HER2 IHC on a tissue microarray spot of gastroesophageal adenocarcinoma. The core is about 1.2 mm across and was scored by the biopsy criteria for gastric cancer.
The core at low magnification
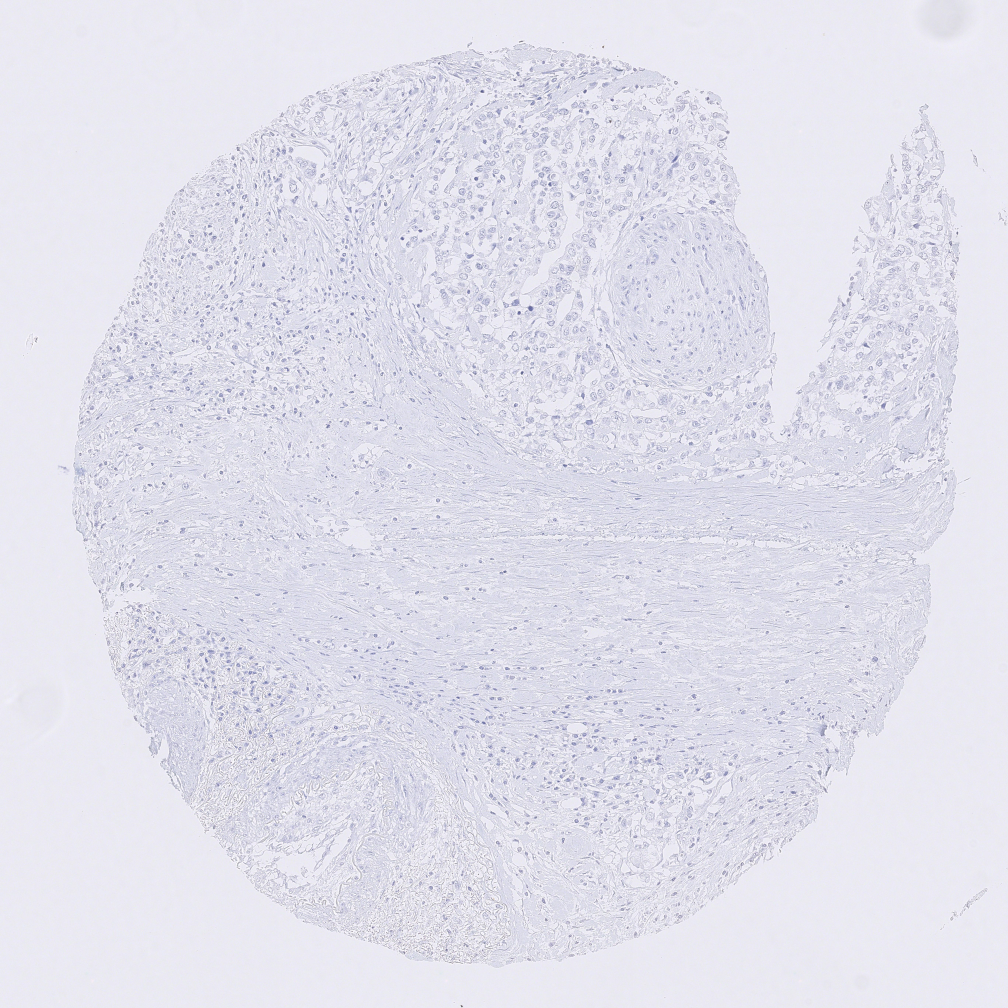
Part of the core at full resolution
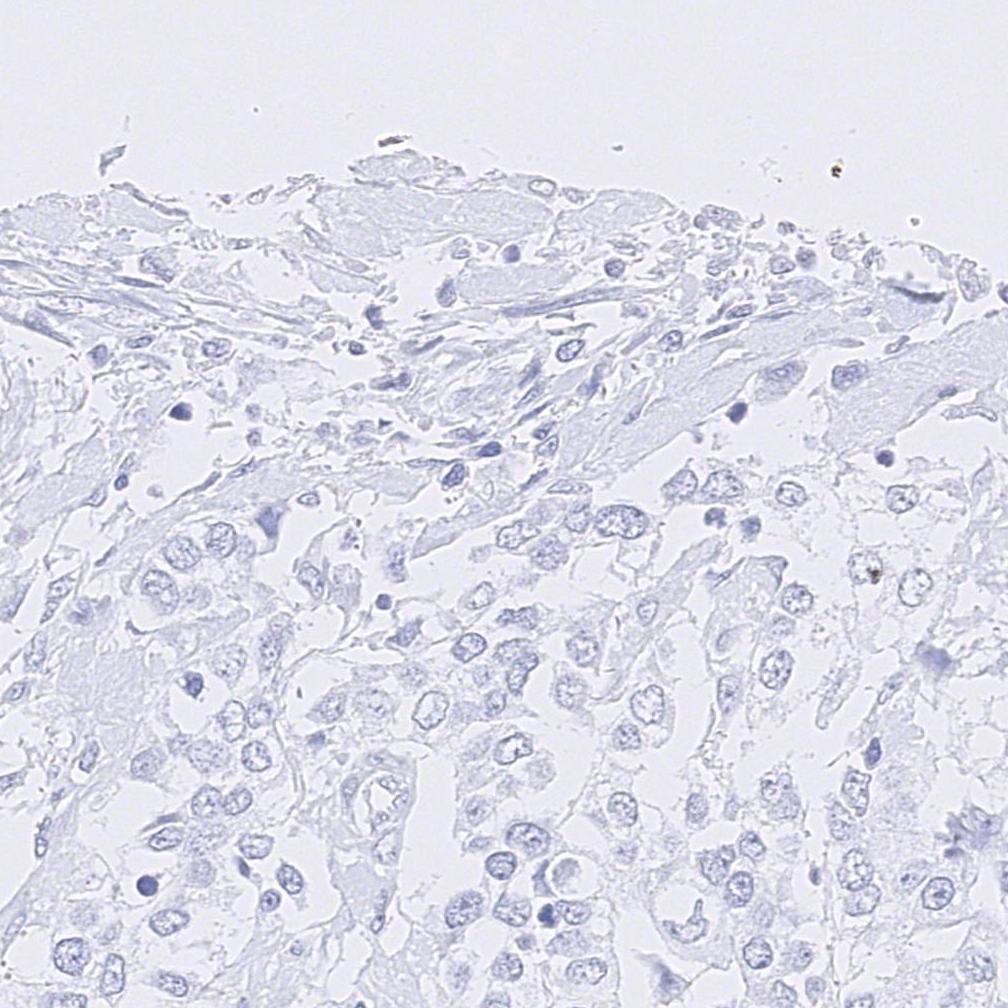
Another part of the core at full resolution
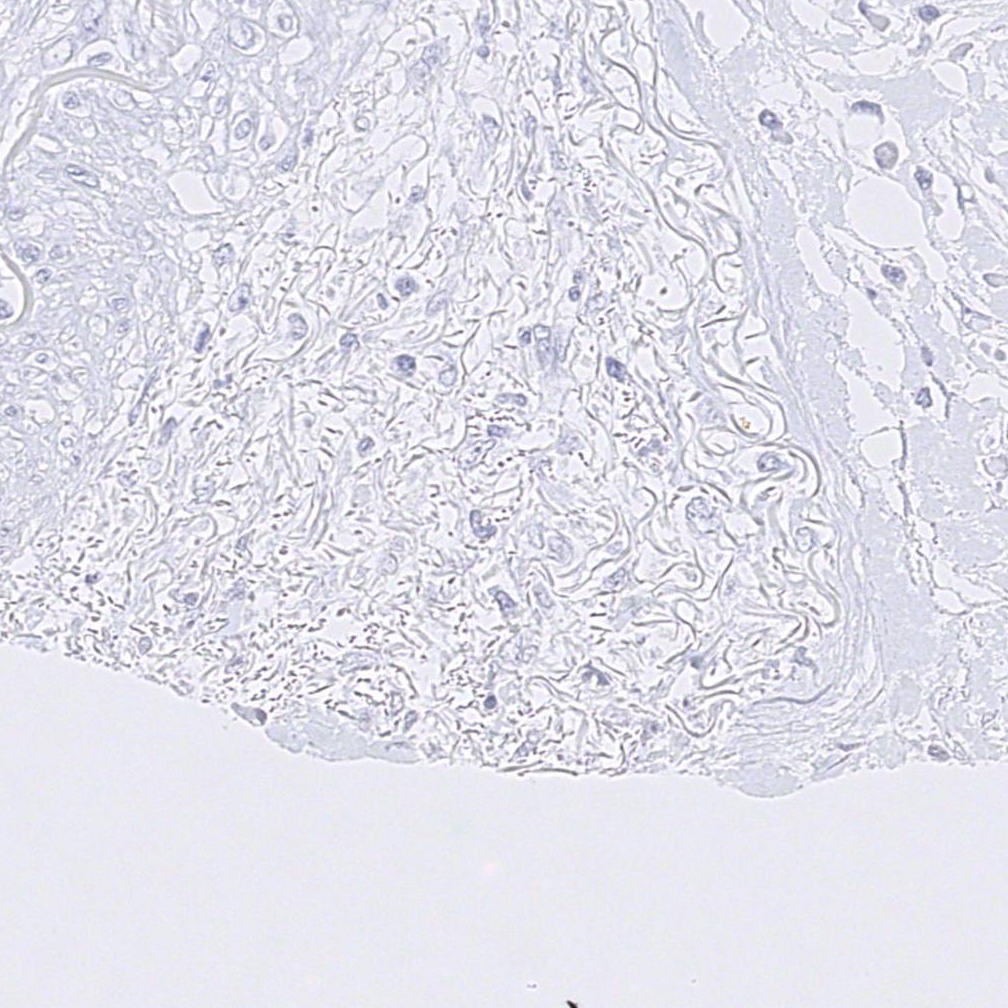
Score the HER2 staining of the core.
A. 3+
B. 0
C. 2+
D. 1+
B. 0